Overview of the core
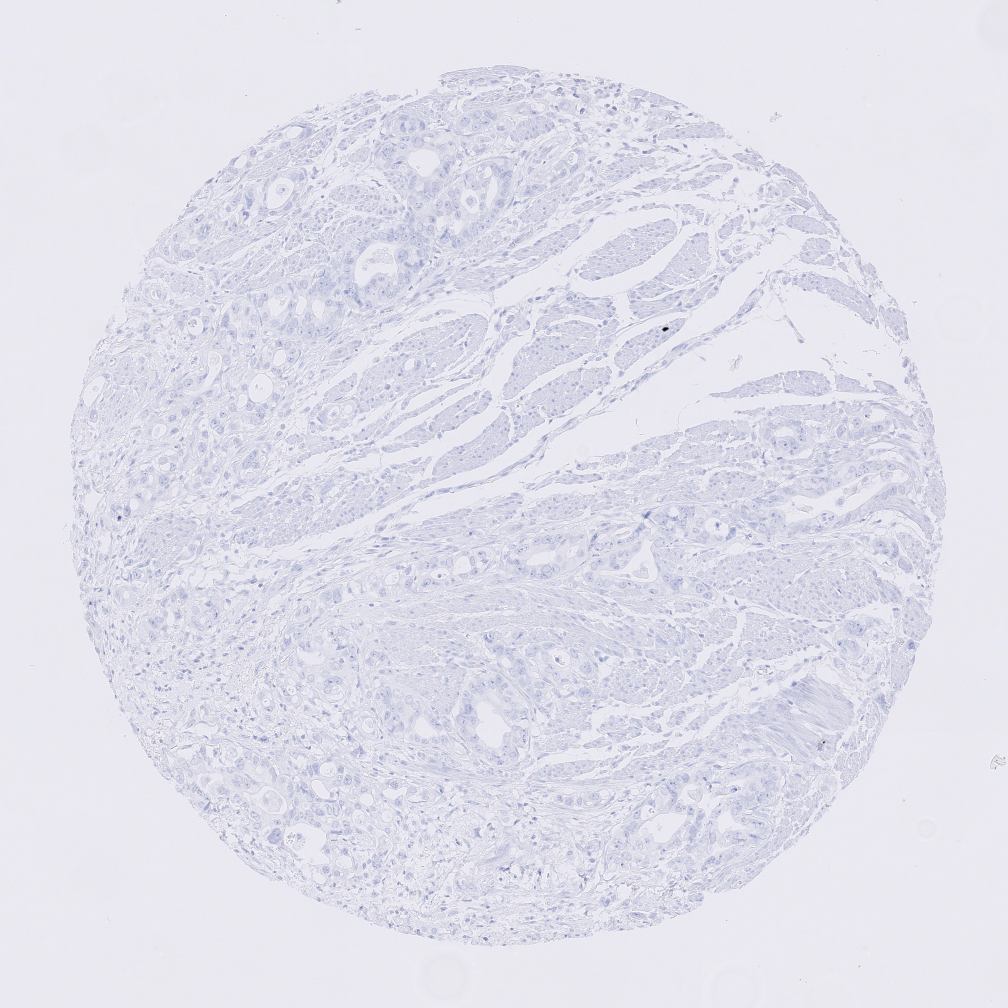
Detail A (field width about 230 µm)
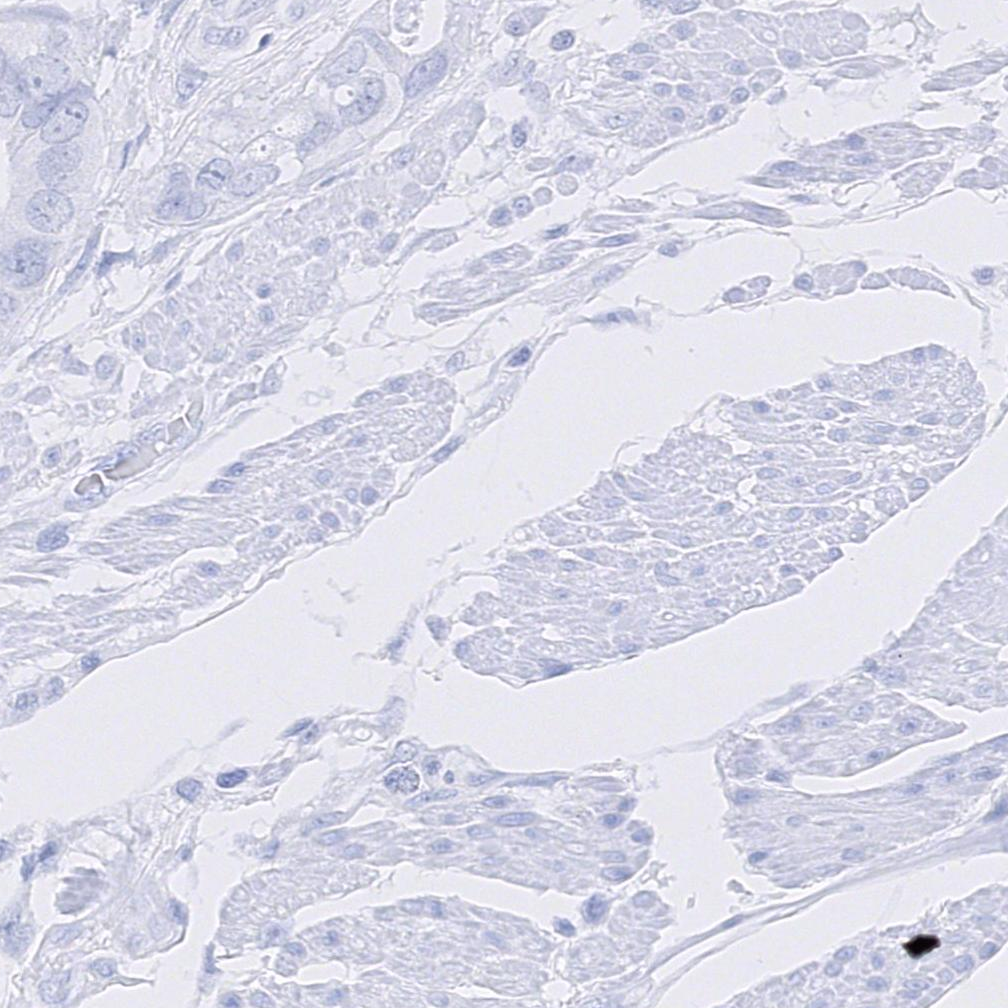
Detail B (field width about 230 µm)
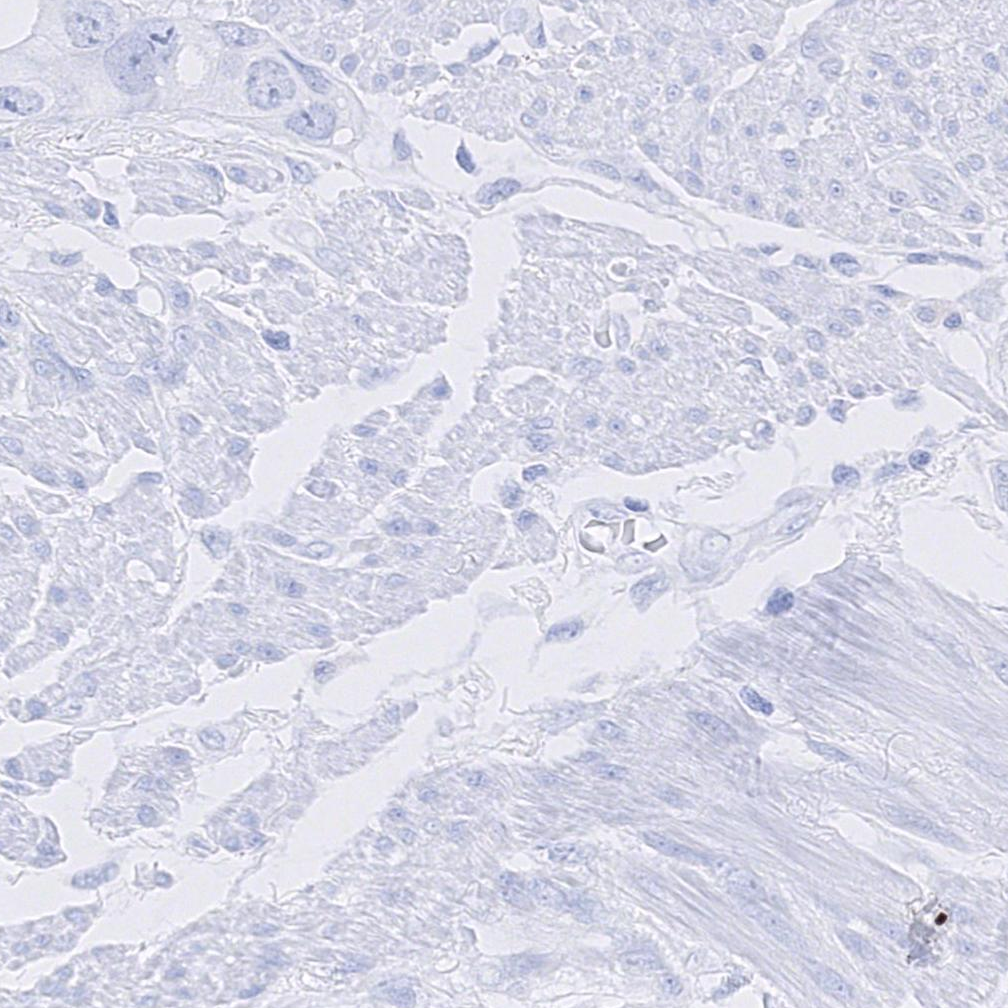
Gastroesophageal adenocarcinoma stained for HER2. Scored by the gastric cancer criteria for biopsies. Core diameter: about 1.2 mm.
HER2 score: 0
Interpretation: negative